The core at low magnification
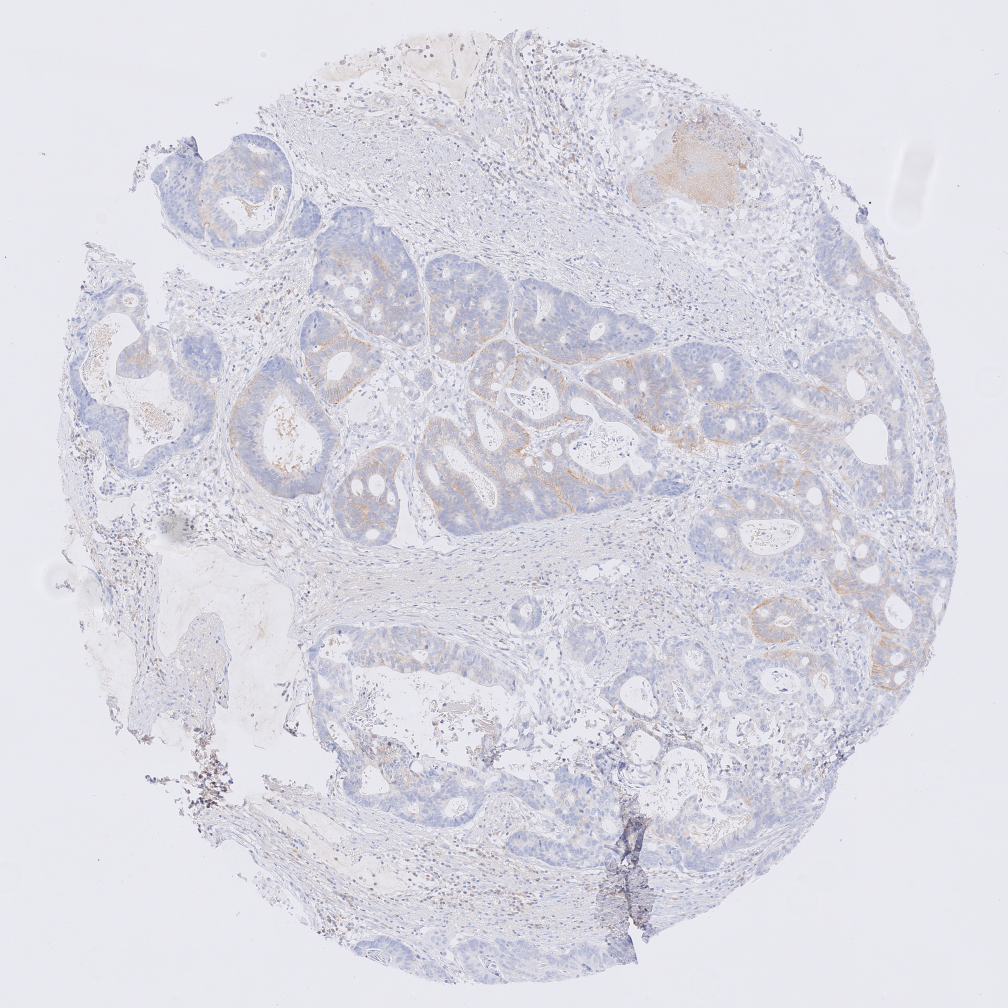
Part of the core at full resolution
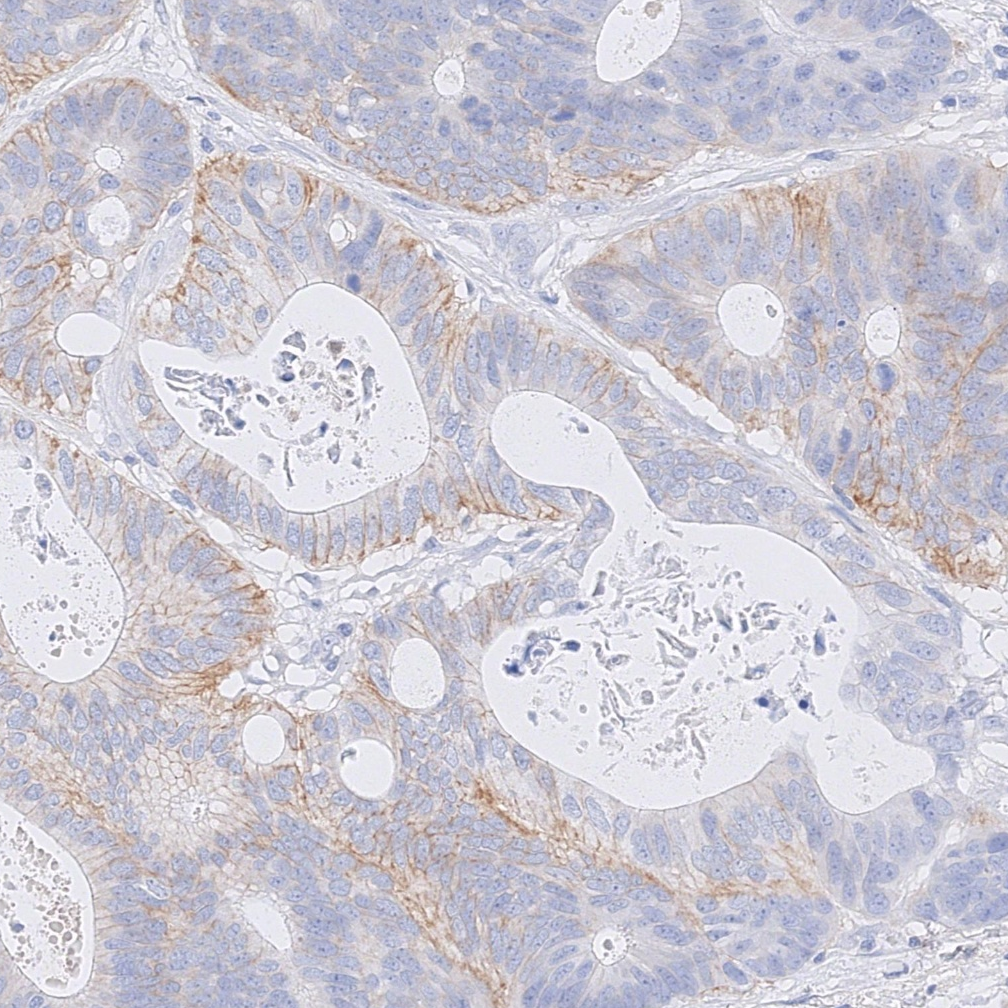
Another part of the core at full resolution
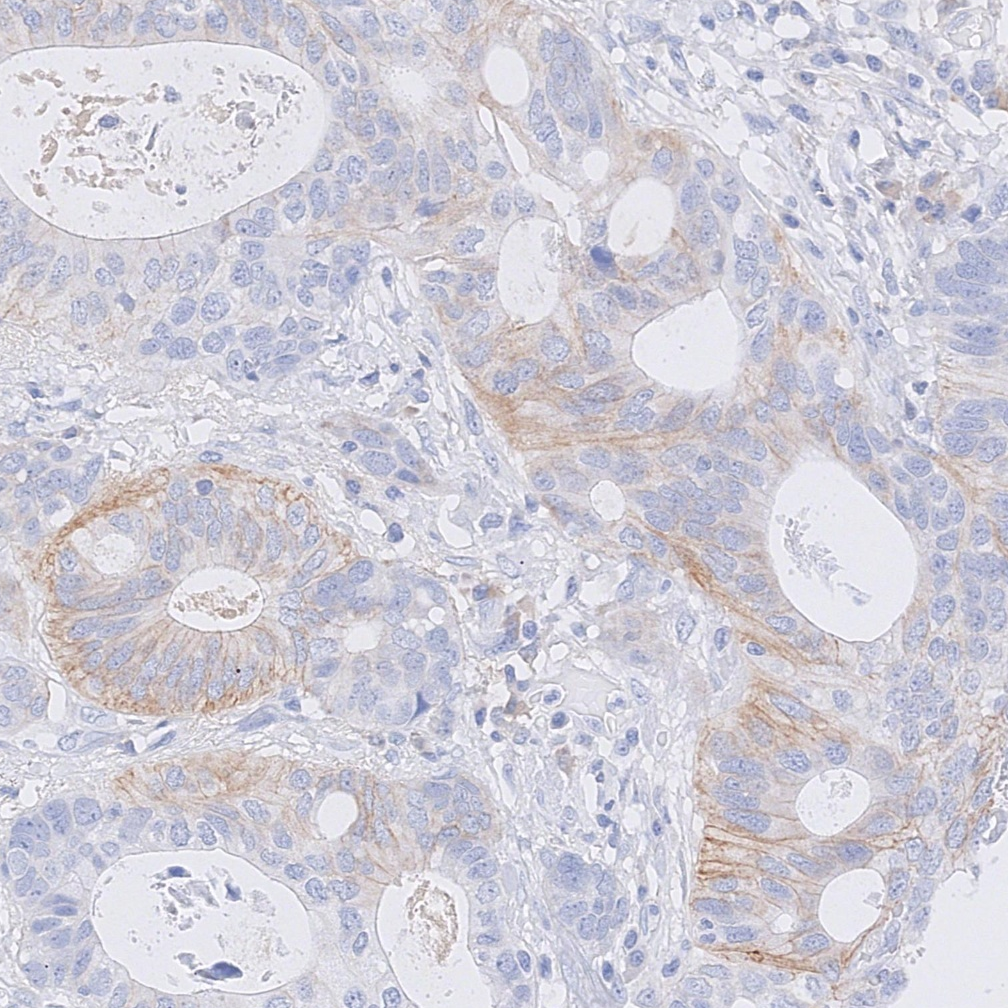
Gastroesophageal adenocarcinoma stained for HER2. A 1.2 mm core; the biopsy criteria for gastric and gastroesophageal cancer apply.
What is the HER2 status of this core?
This core's HER2 status is negative.